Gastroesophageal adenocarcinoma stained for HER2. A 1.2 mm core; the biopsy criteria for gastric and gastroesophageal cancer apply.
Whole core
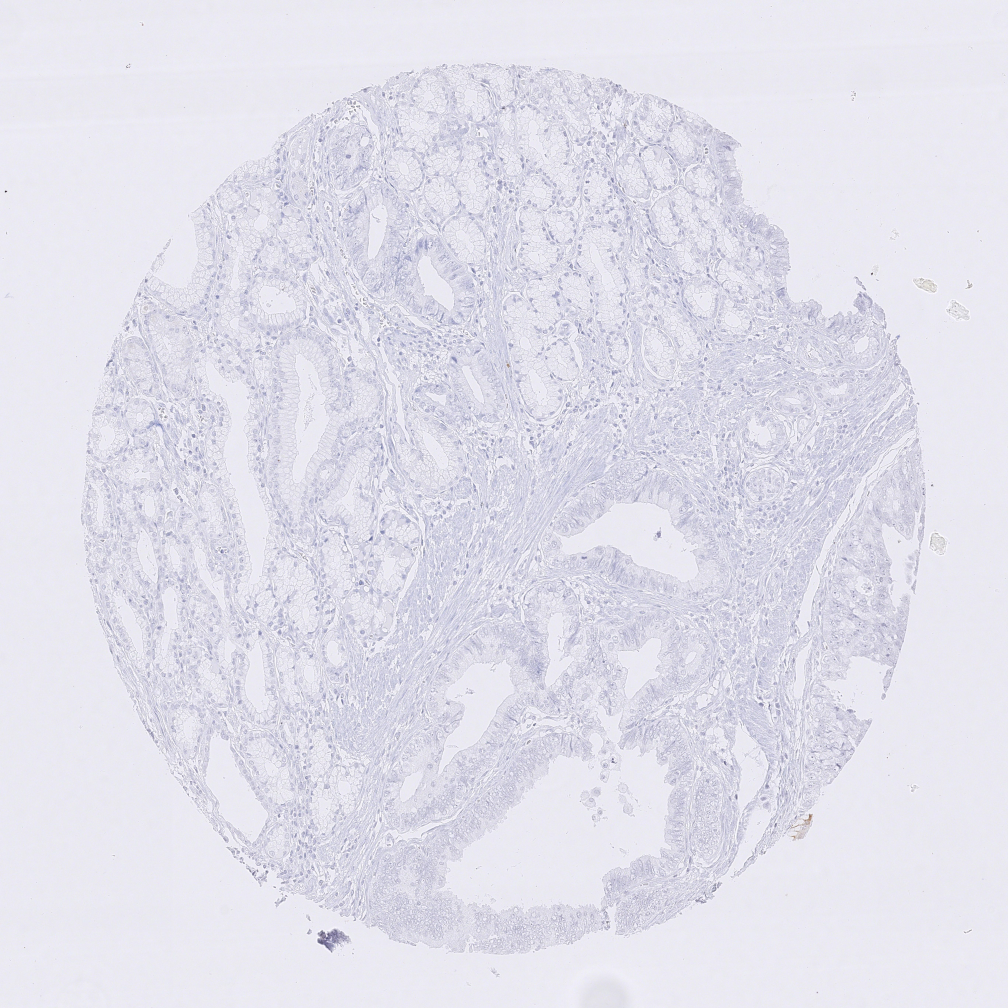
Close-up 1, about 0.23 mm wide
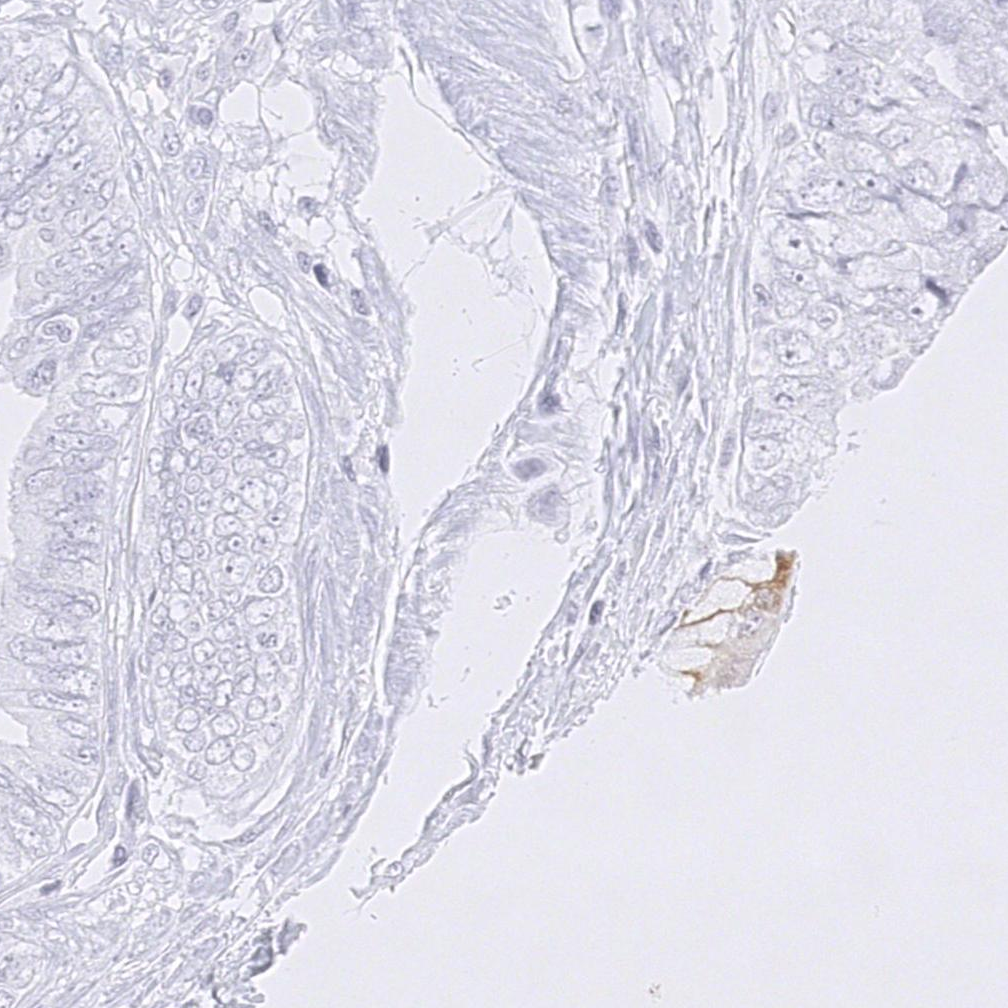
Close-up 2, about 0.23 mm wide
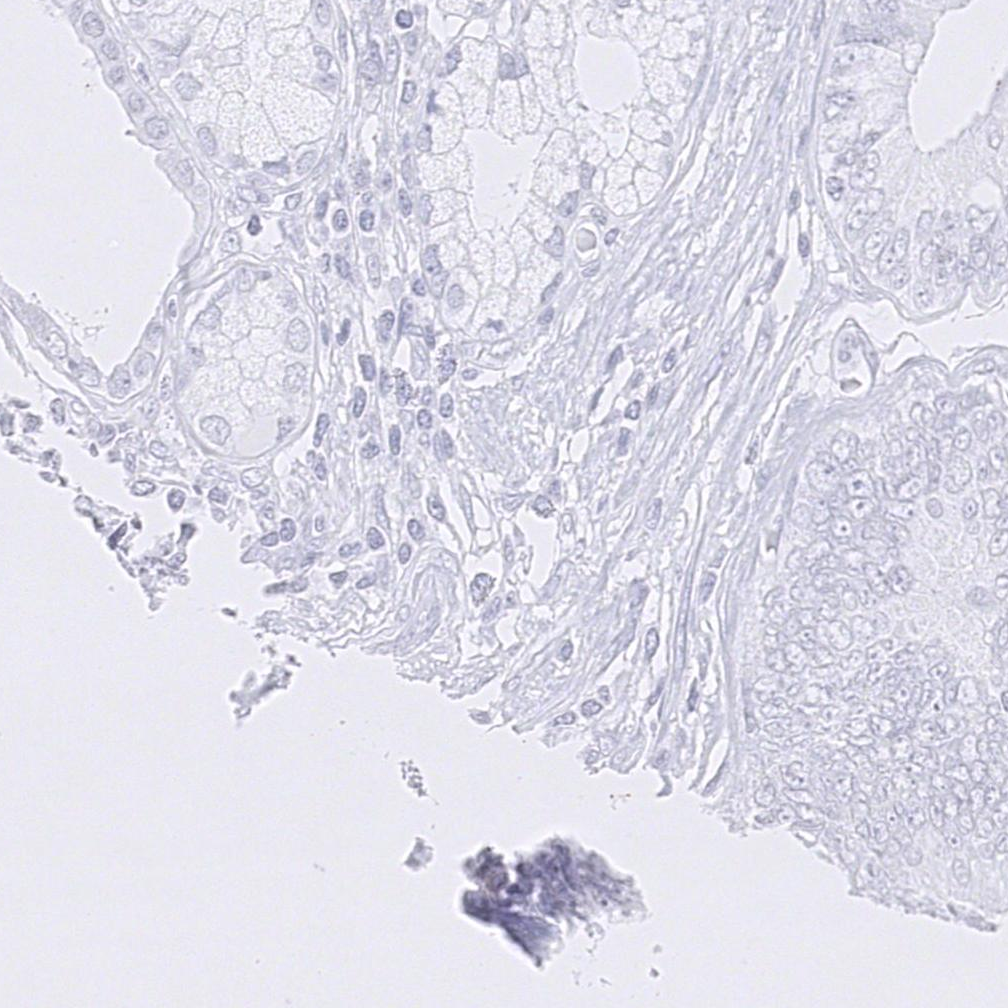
IHC score: 0
Interpretation: negative